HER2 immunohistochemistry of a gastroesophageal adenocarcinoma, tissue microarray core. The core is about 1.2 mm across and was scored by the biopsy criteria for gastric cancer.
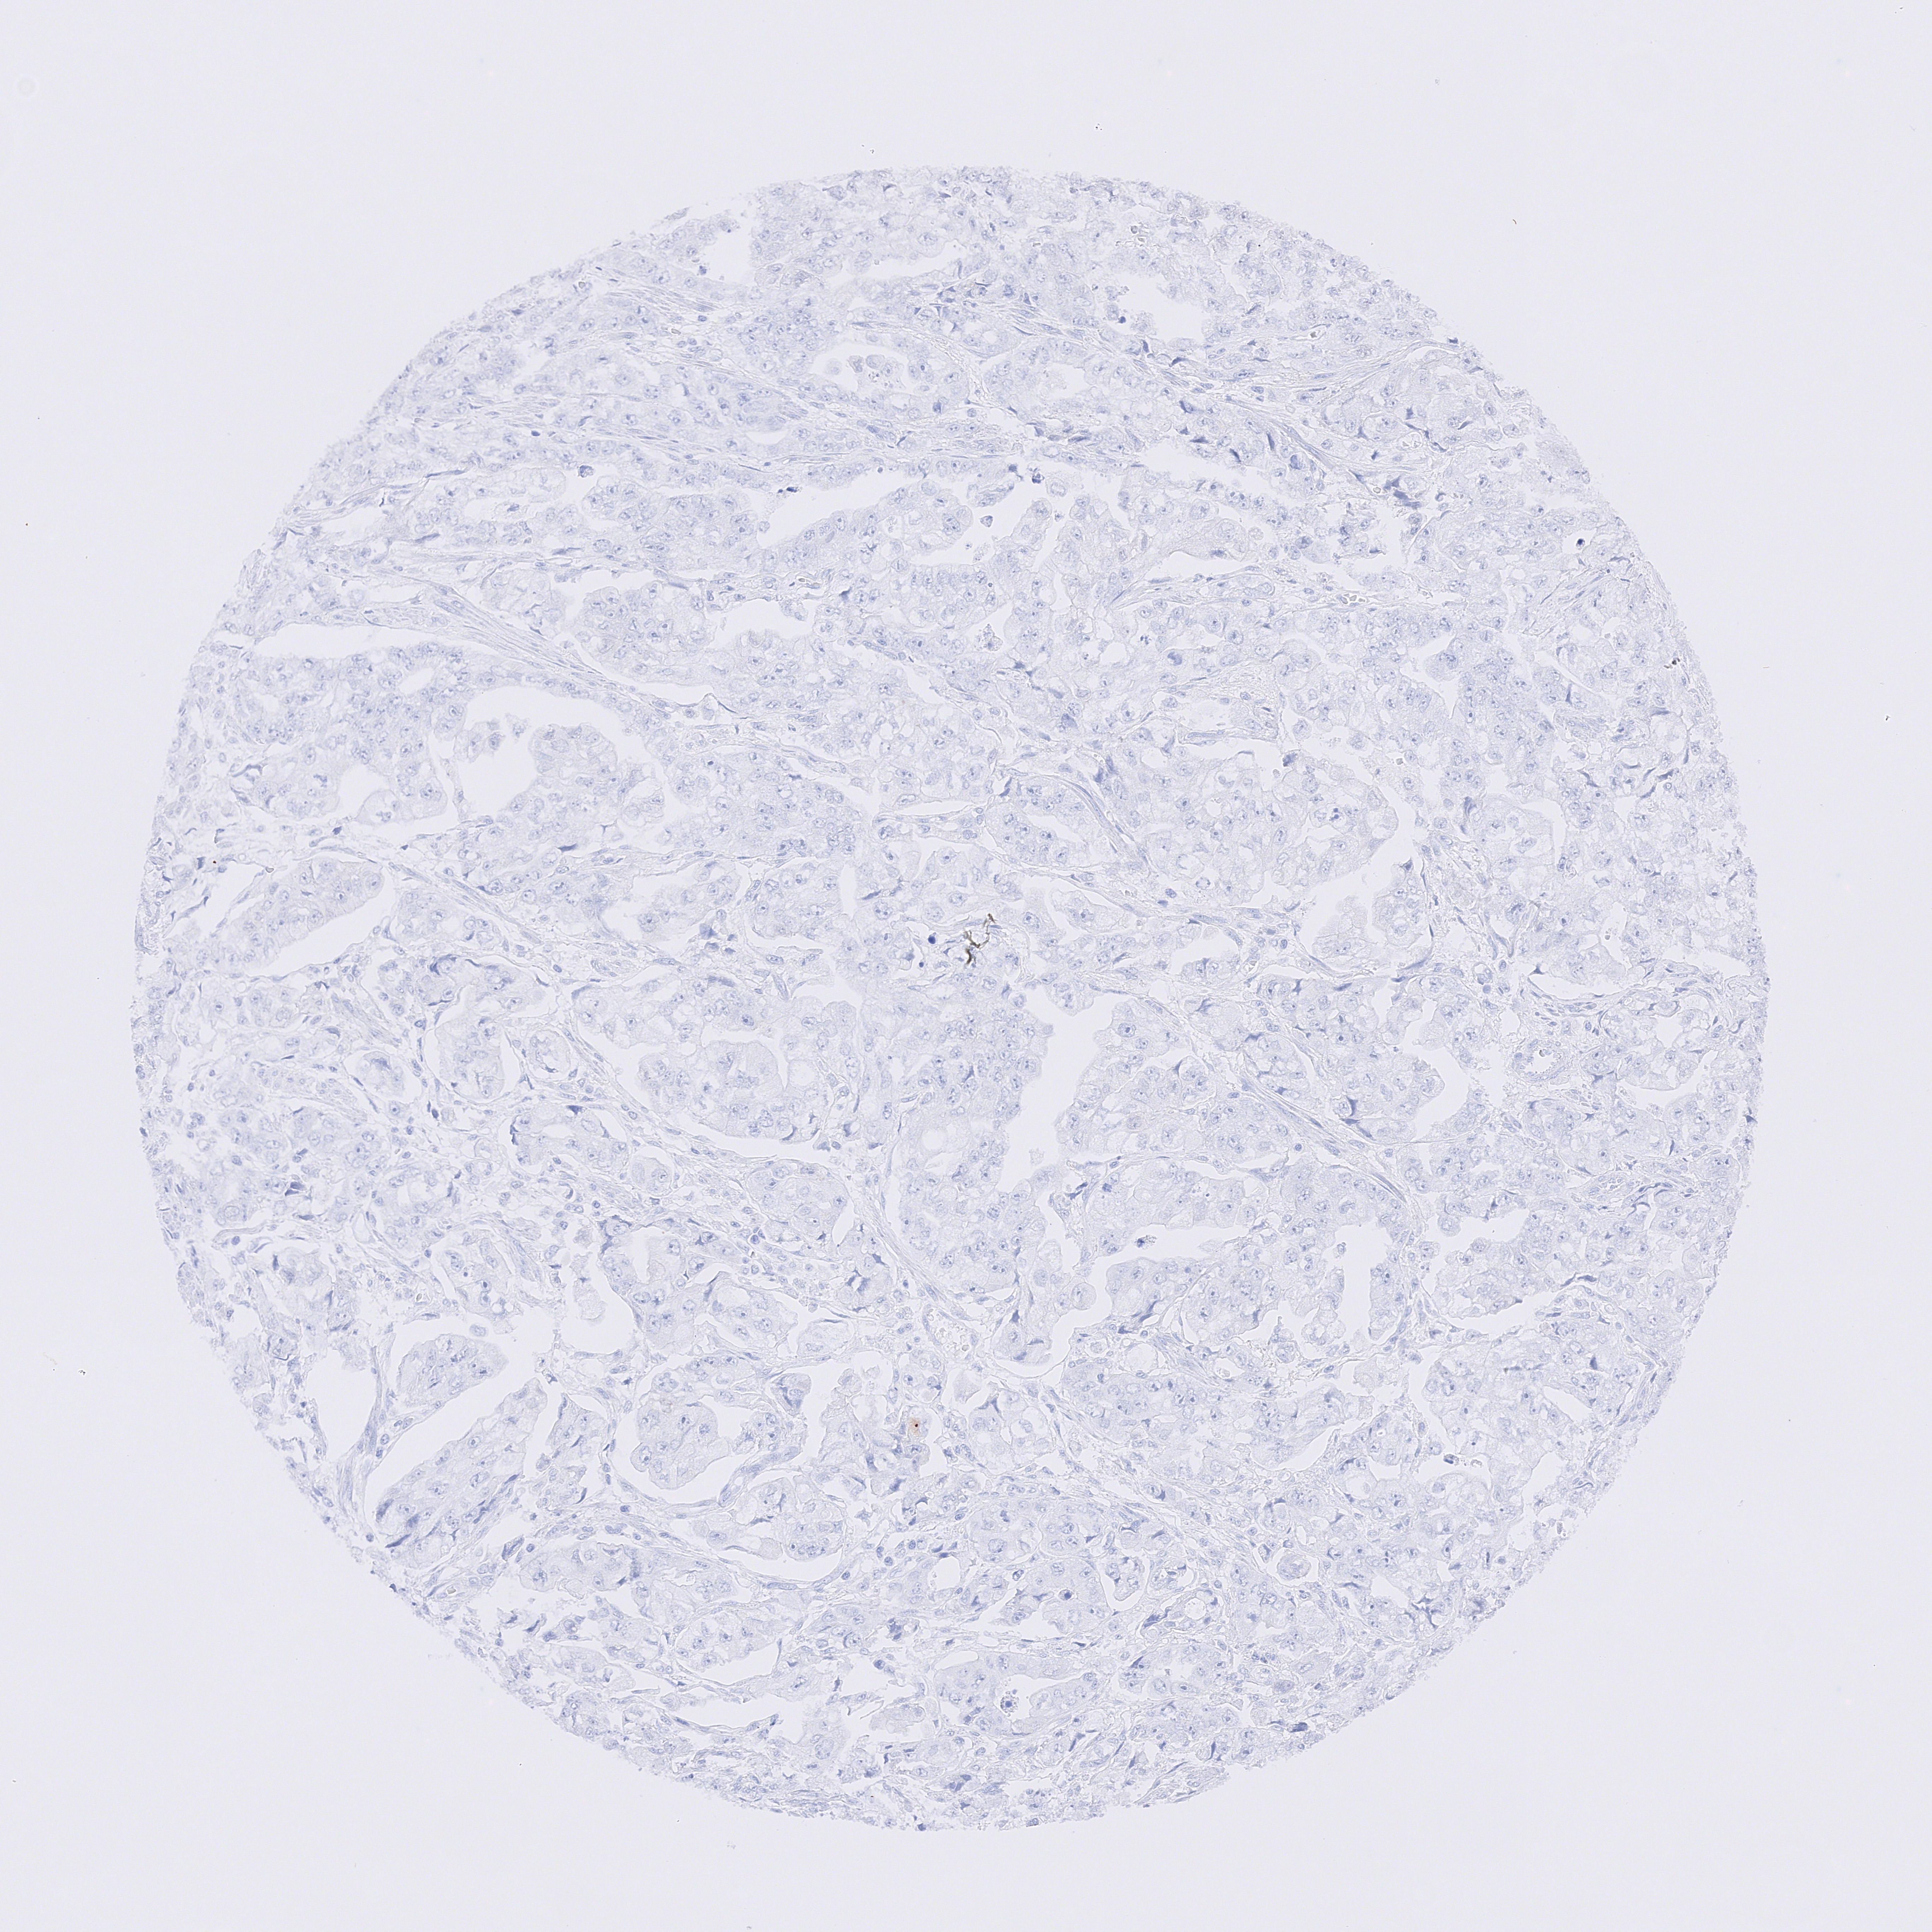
HER2 score: 0 (negative).